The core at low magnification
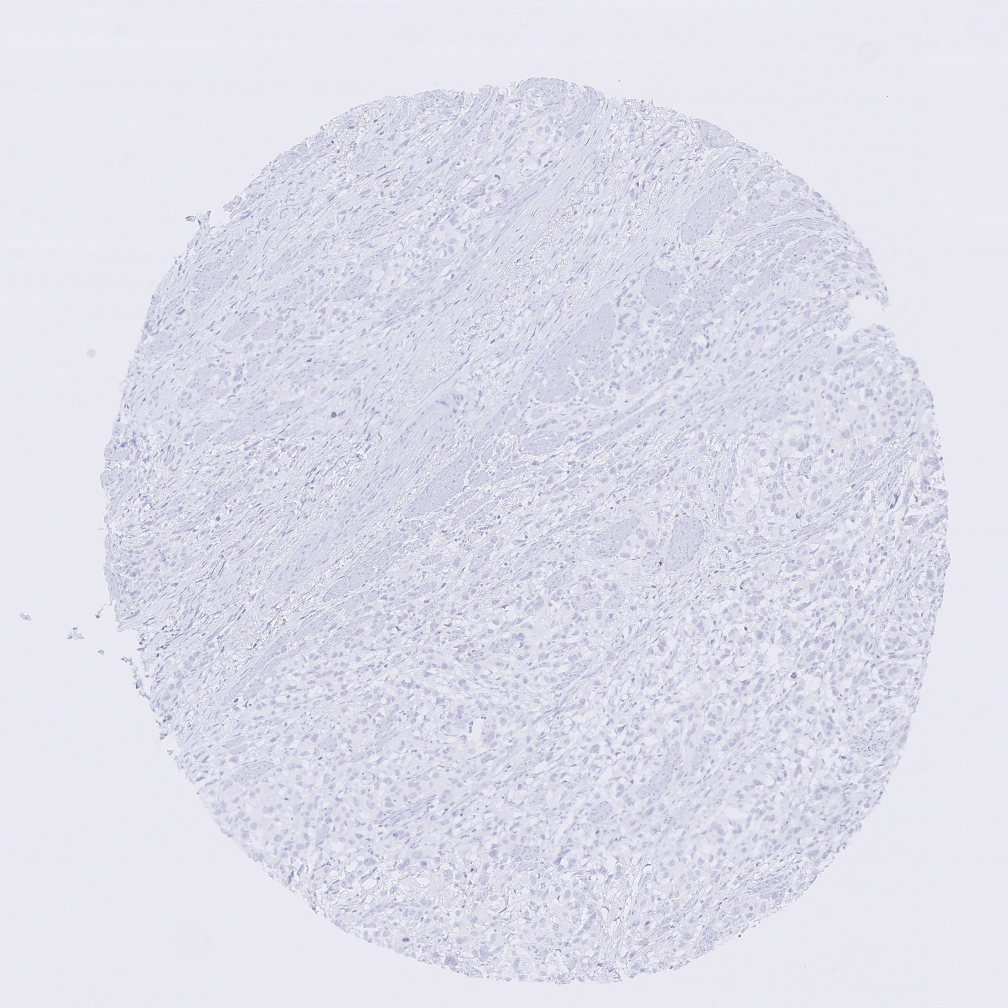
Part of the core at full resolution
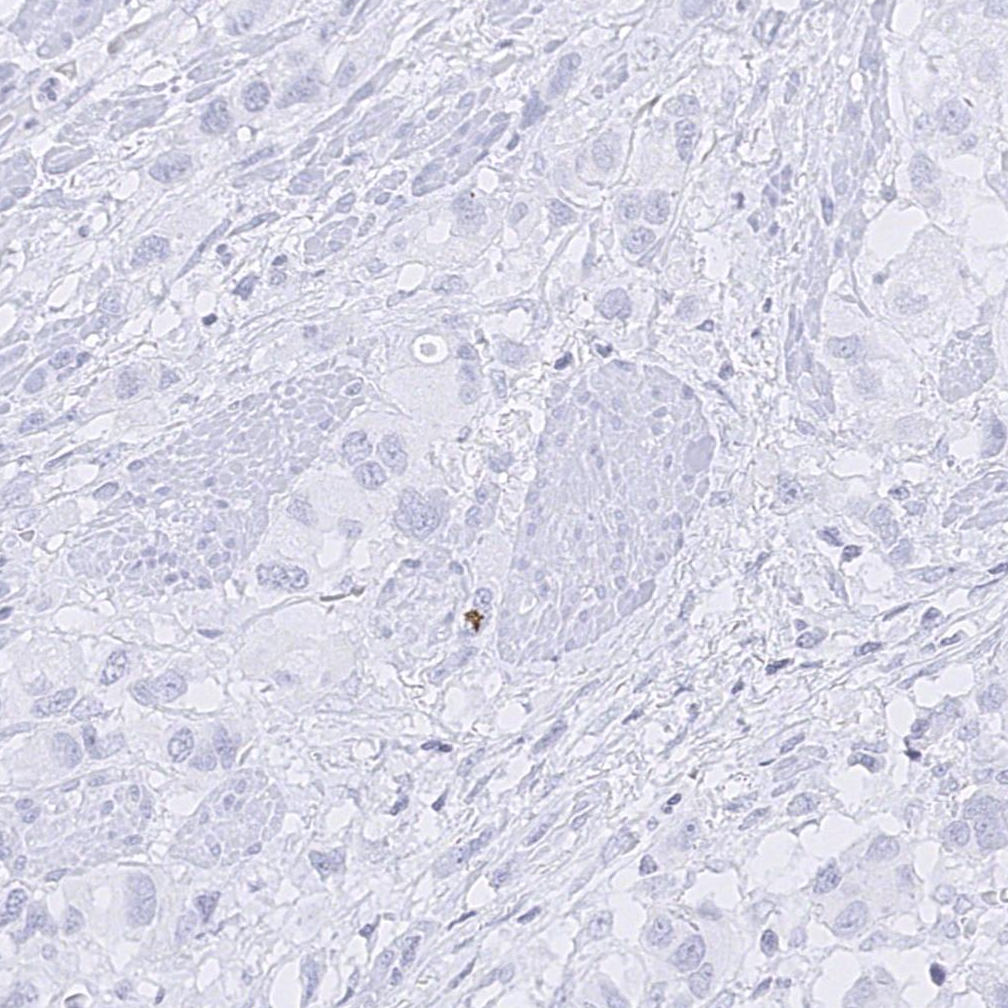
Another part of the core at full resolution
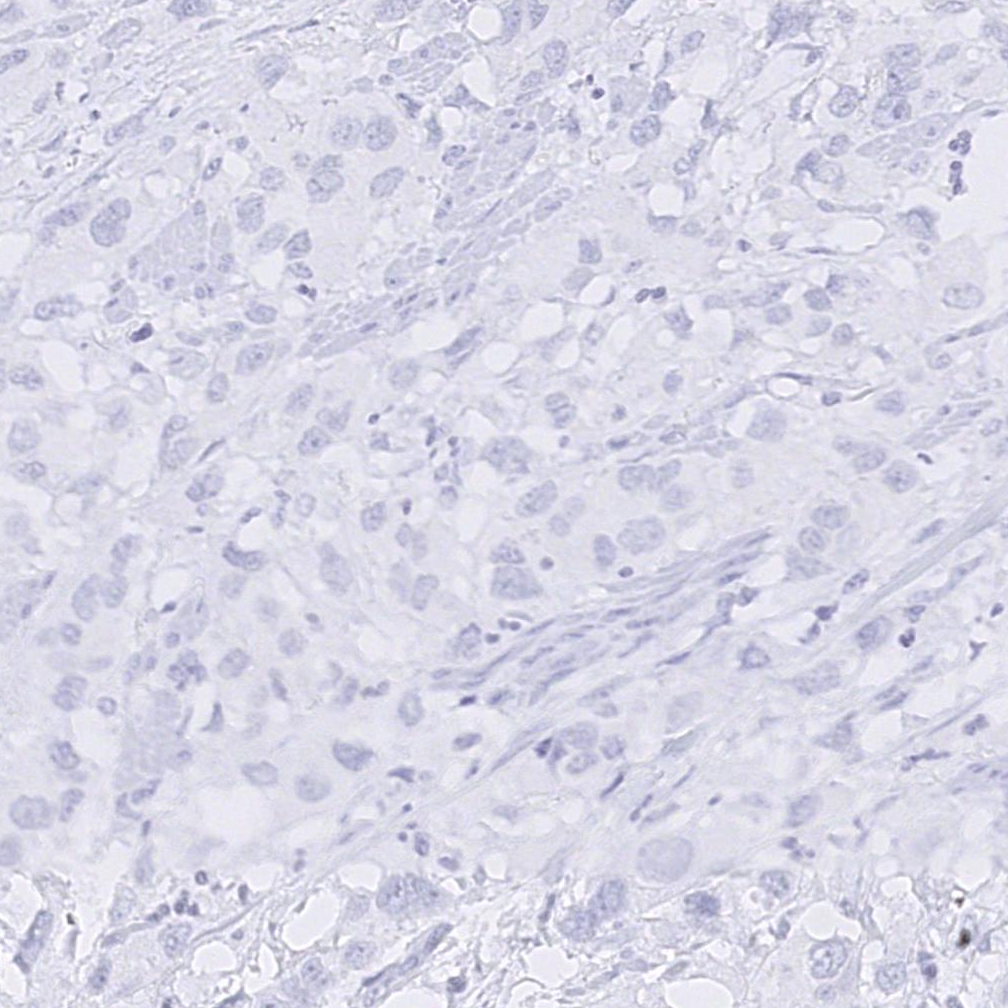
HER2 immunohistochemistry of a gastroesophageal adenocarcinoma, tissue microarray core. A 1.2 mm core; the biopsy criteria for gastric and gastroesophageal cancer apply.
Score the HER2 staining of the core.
HER2 score 0, defined as no group of 5 or more tumor cells with membrane staining. The result is negative.